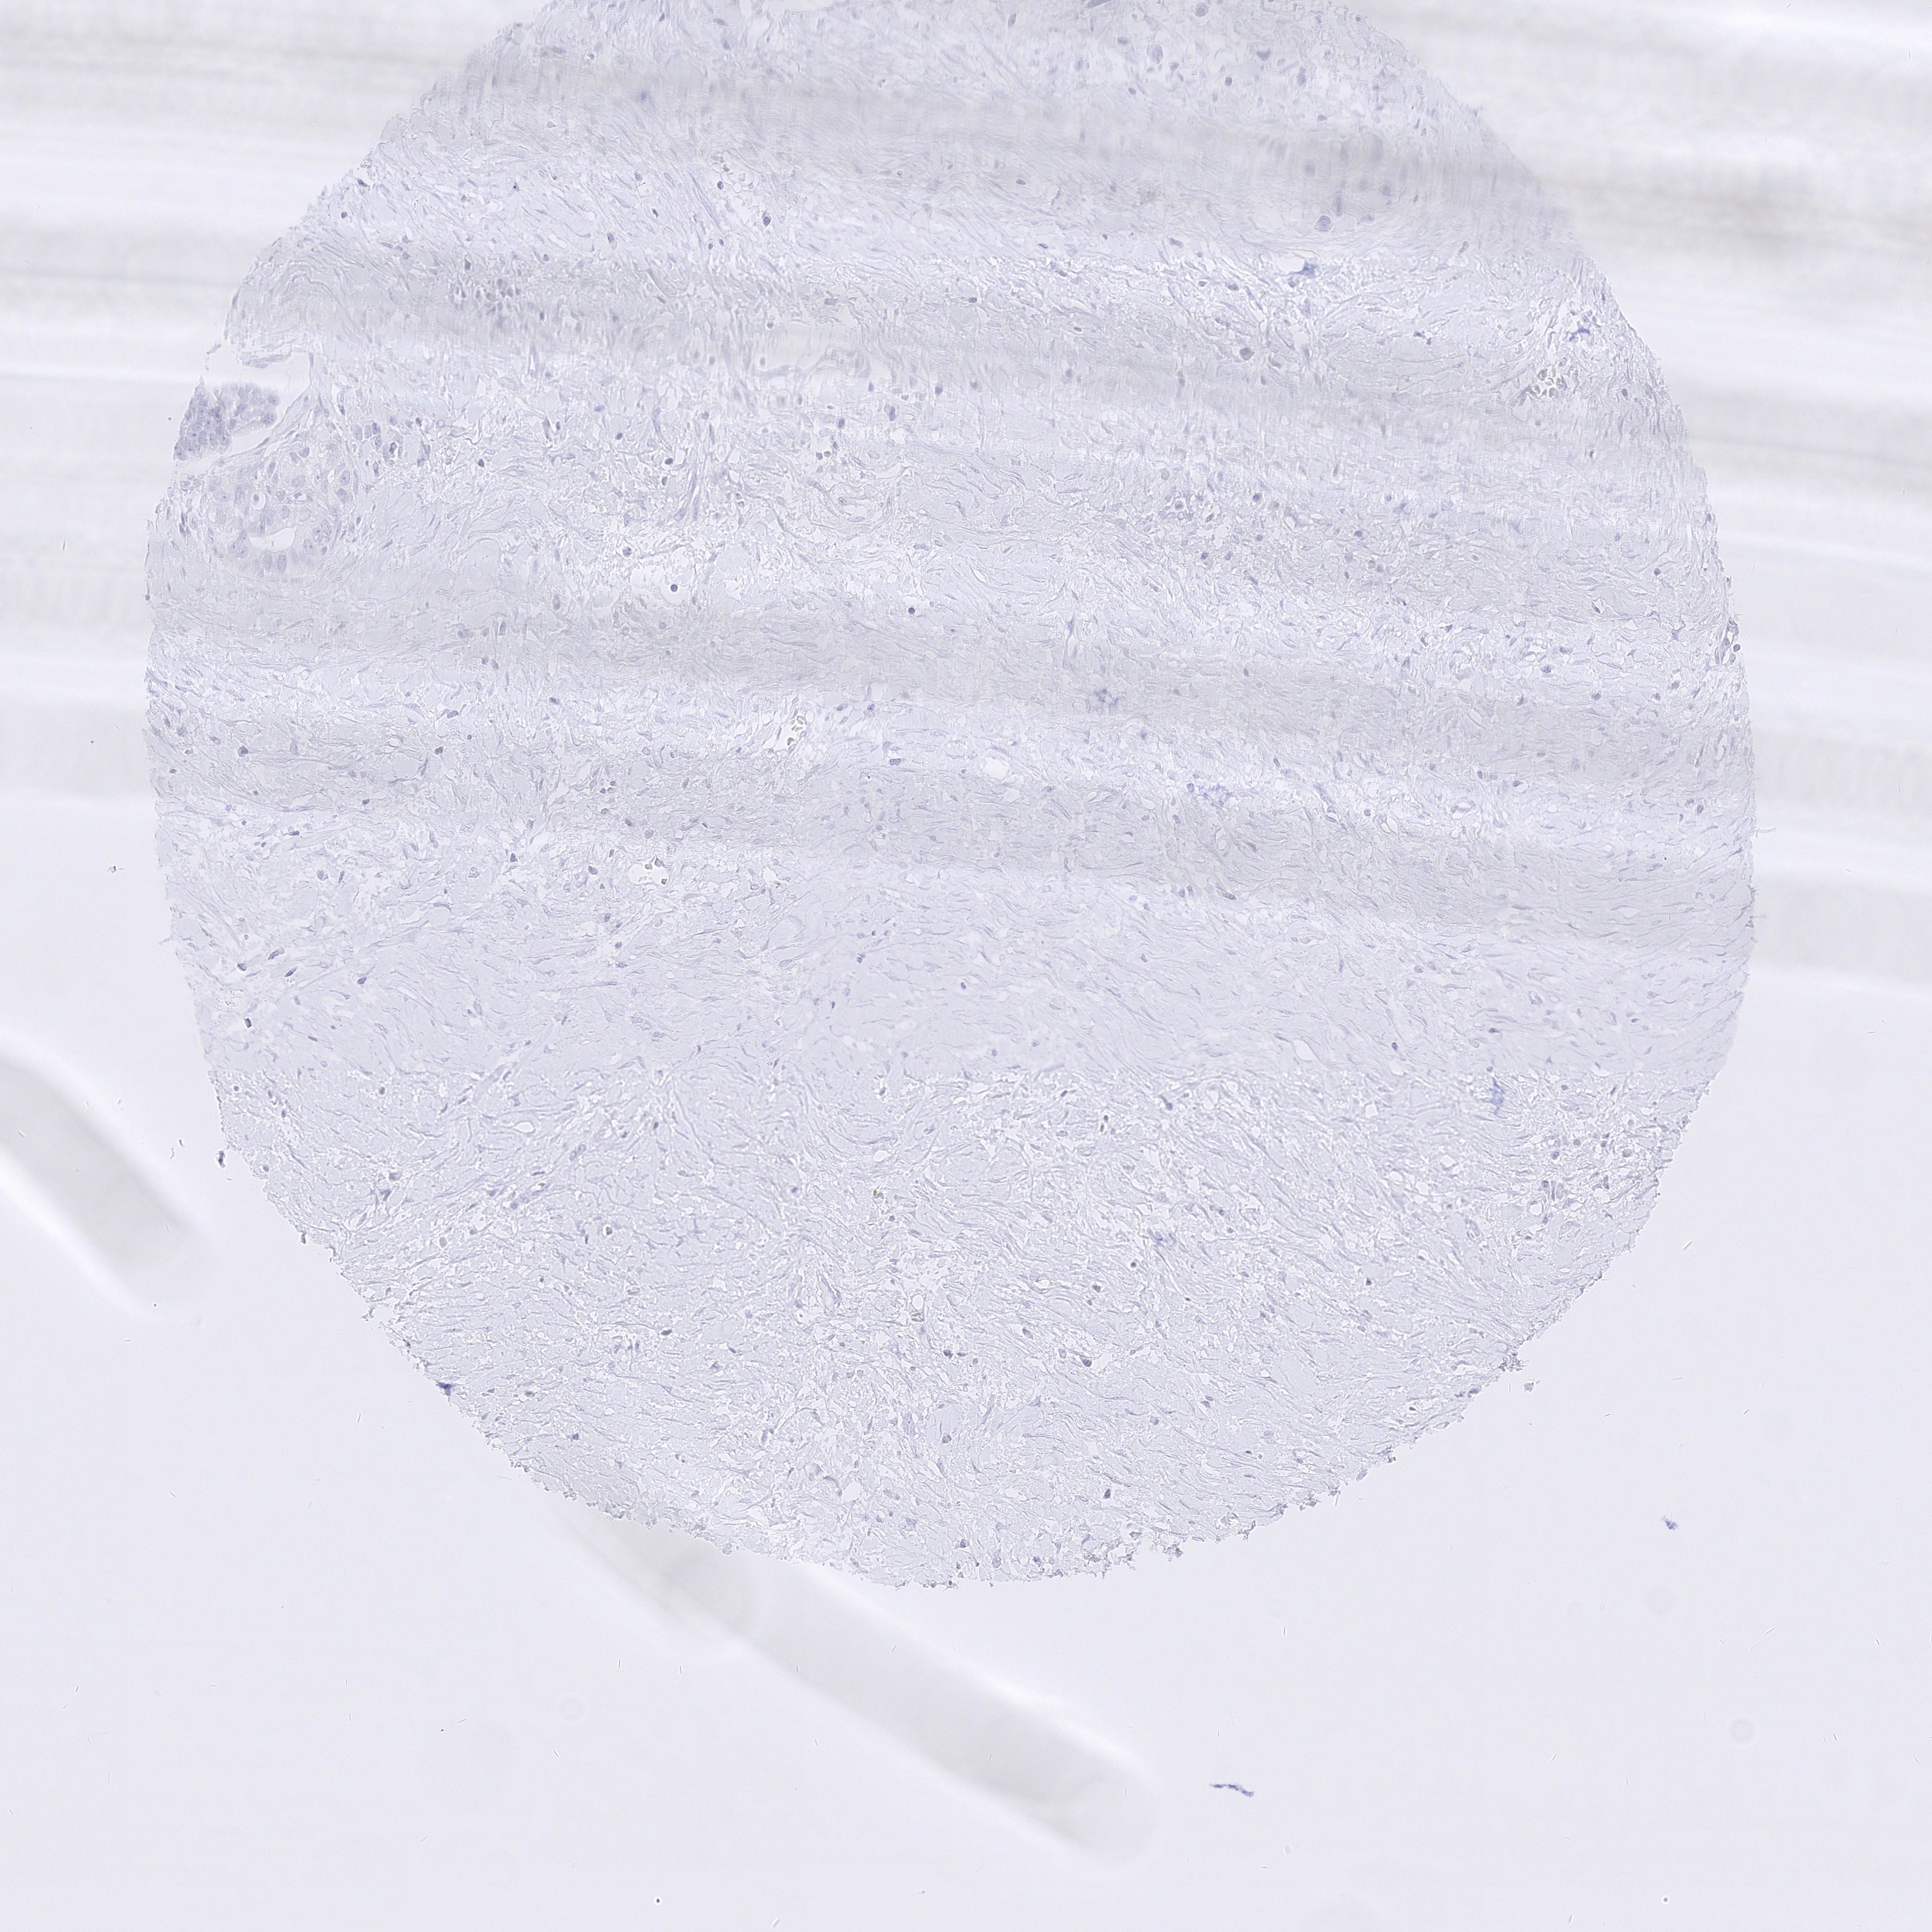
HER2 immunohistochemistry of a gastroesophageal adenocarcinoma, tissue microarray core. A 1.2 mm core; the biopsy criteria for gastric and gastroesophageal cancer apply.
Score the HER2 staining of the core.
Negative for HER2 by immunohistochemistry (score 0).